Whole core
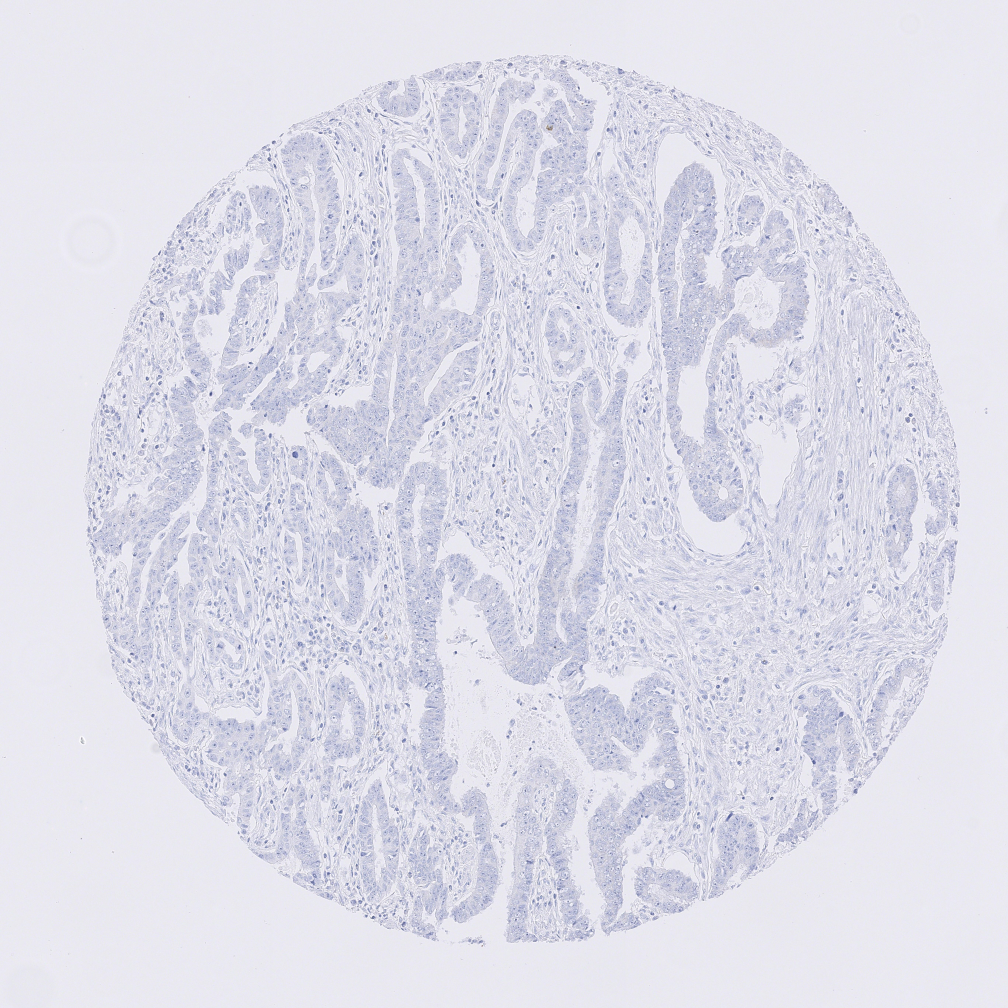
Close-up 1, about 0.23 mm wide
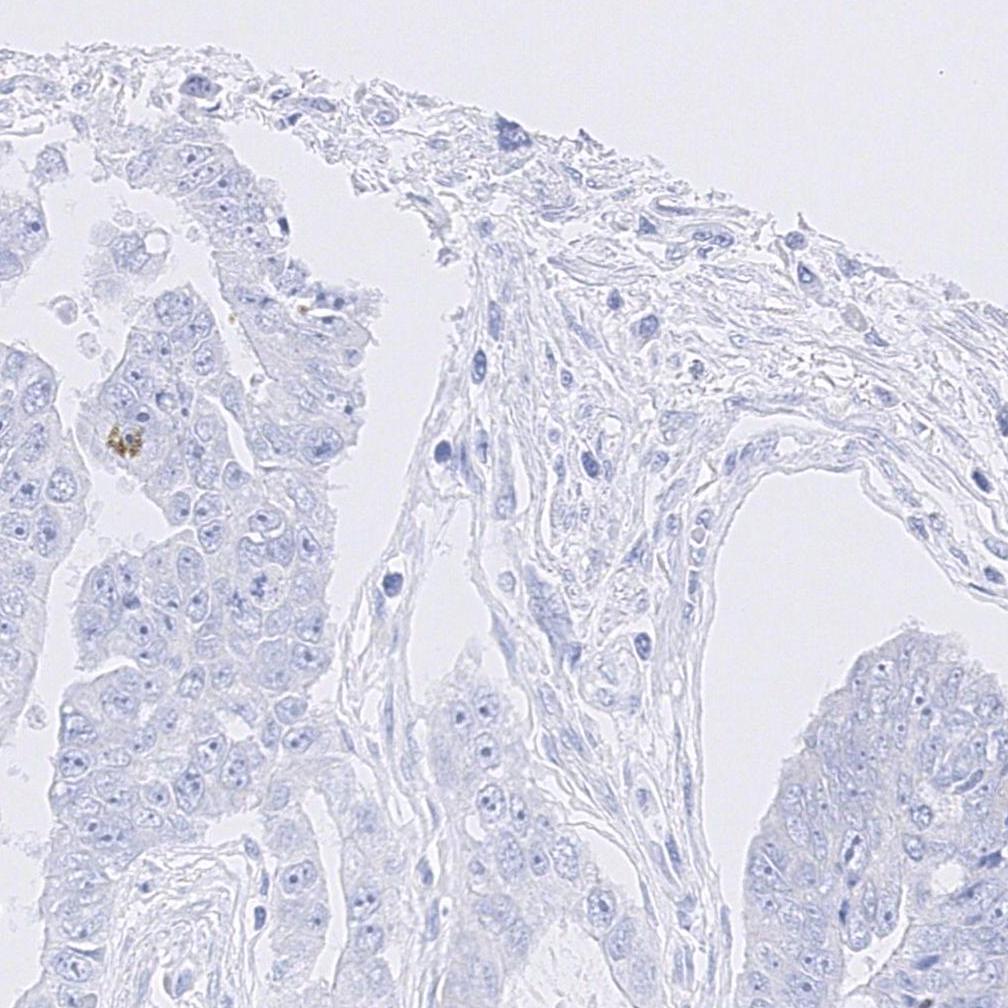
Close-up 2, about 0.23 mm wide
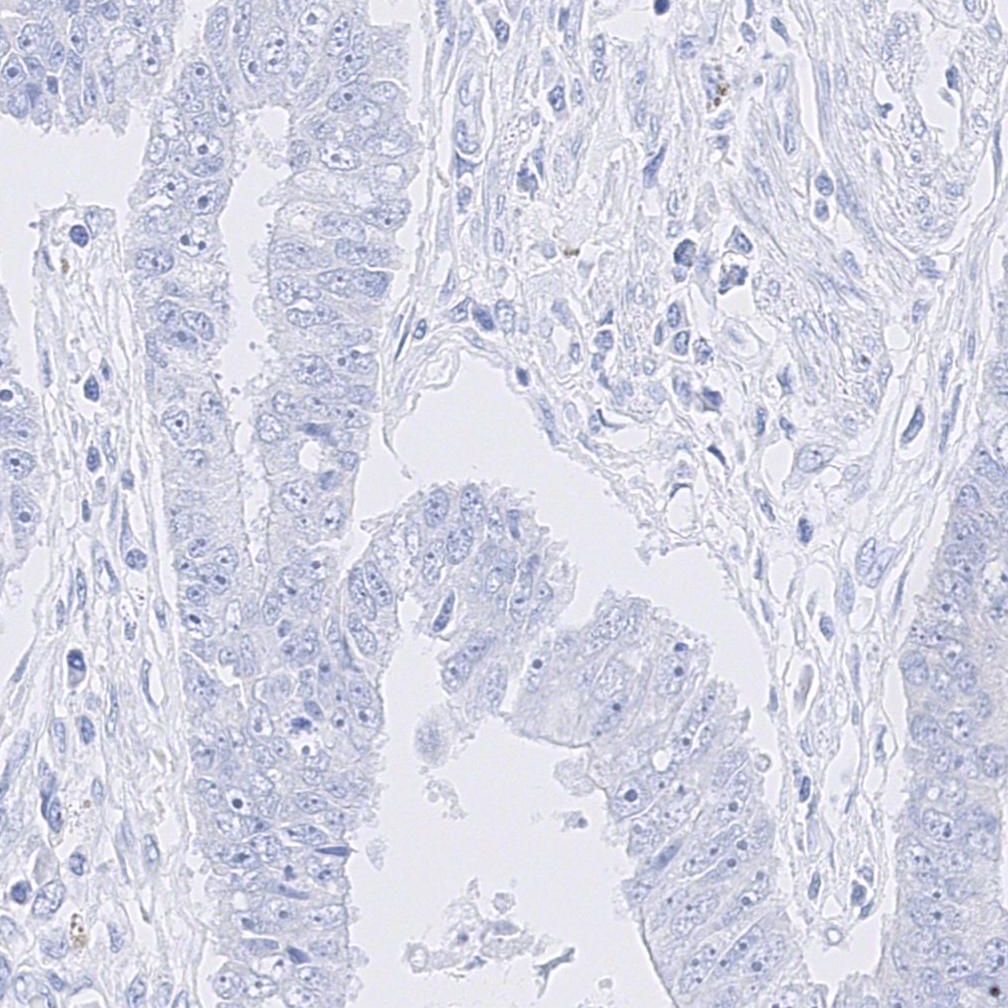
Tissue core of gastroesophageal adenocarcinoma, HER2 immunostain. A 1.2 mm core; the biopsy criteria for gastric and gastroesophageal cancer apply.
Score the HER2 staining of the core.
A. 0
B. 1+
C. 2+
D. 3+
A. 0